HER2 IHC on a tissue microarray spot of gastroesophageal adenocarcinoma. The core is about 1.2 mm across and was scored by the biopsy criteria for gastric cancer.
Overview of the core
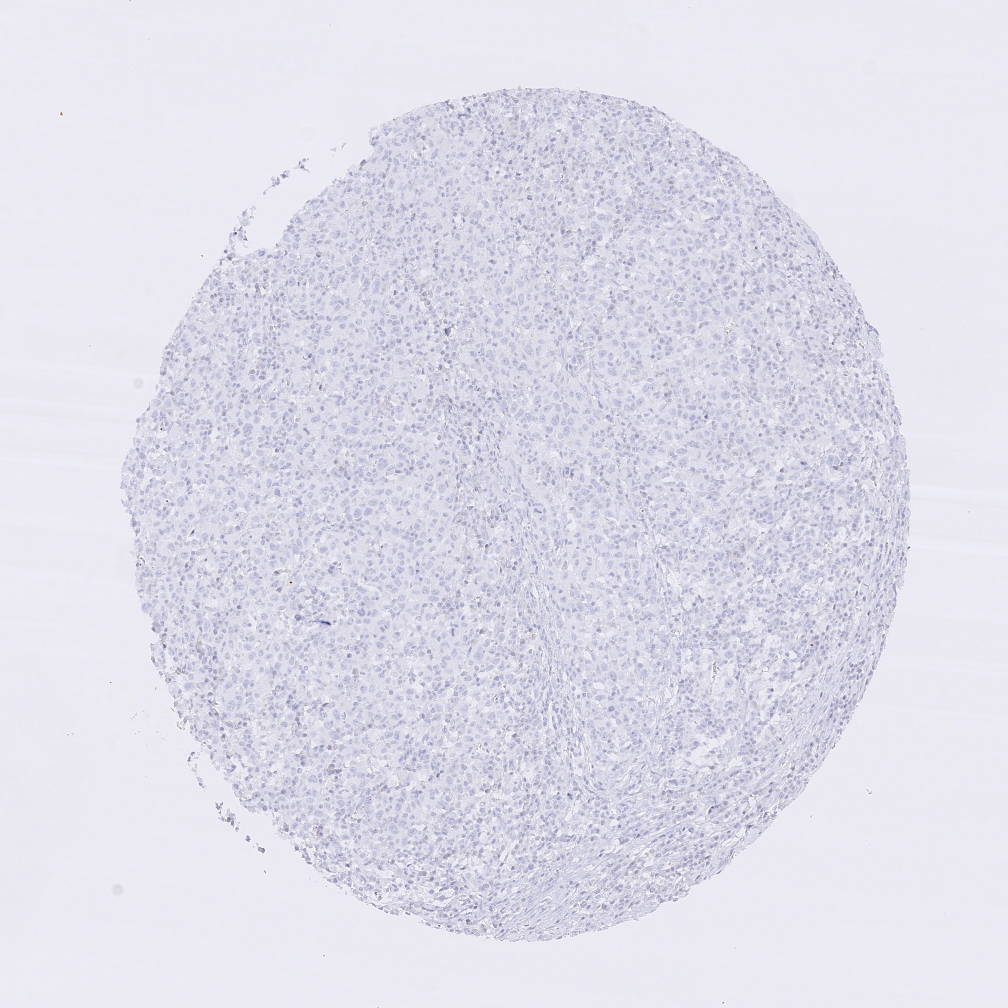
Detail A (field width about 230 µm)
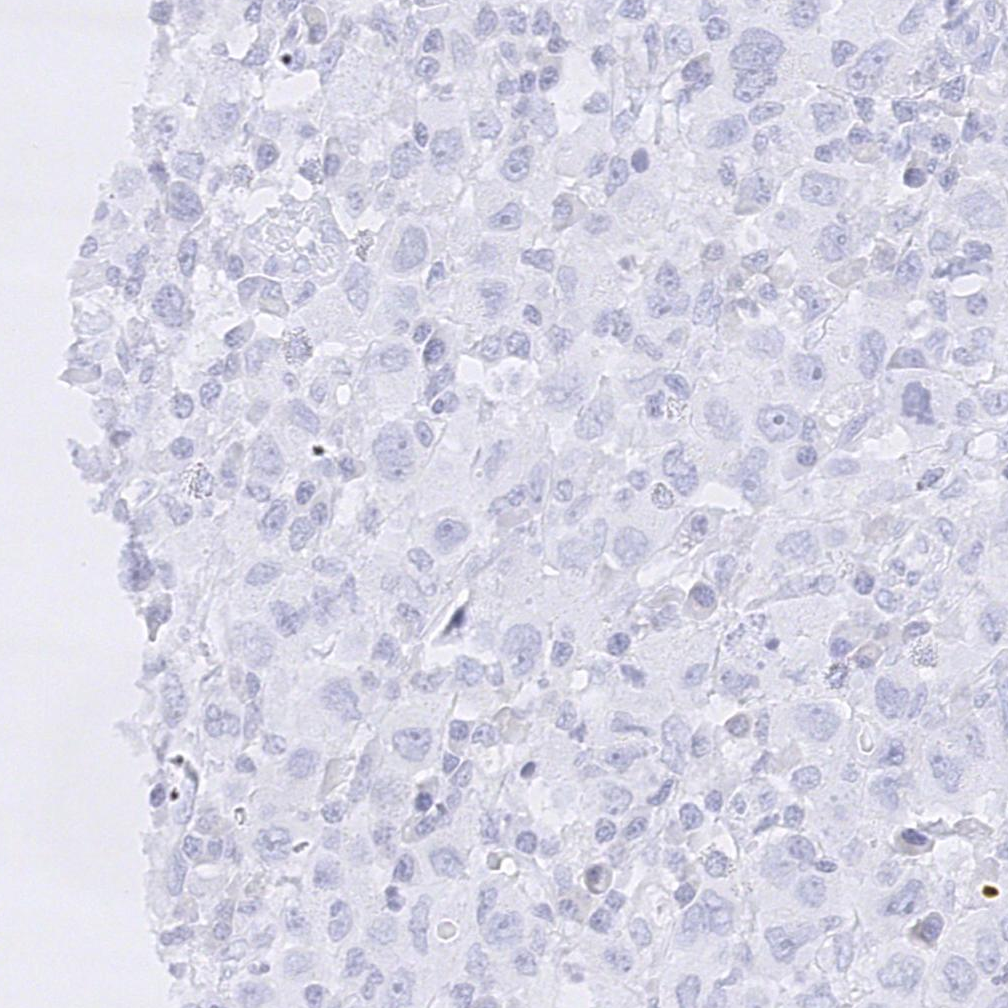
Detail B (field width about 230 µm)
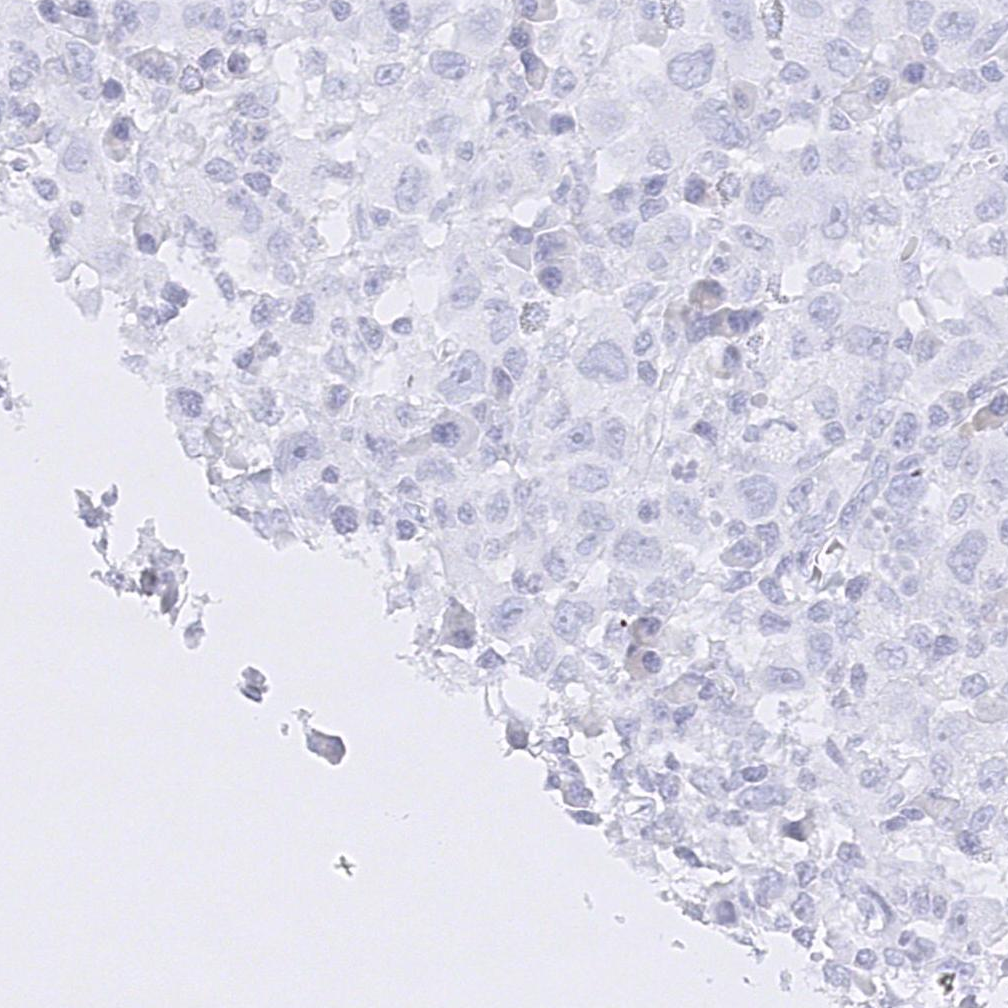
HER2 score: 0
Interpretation: negative